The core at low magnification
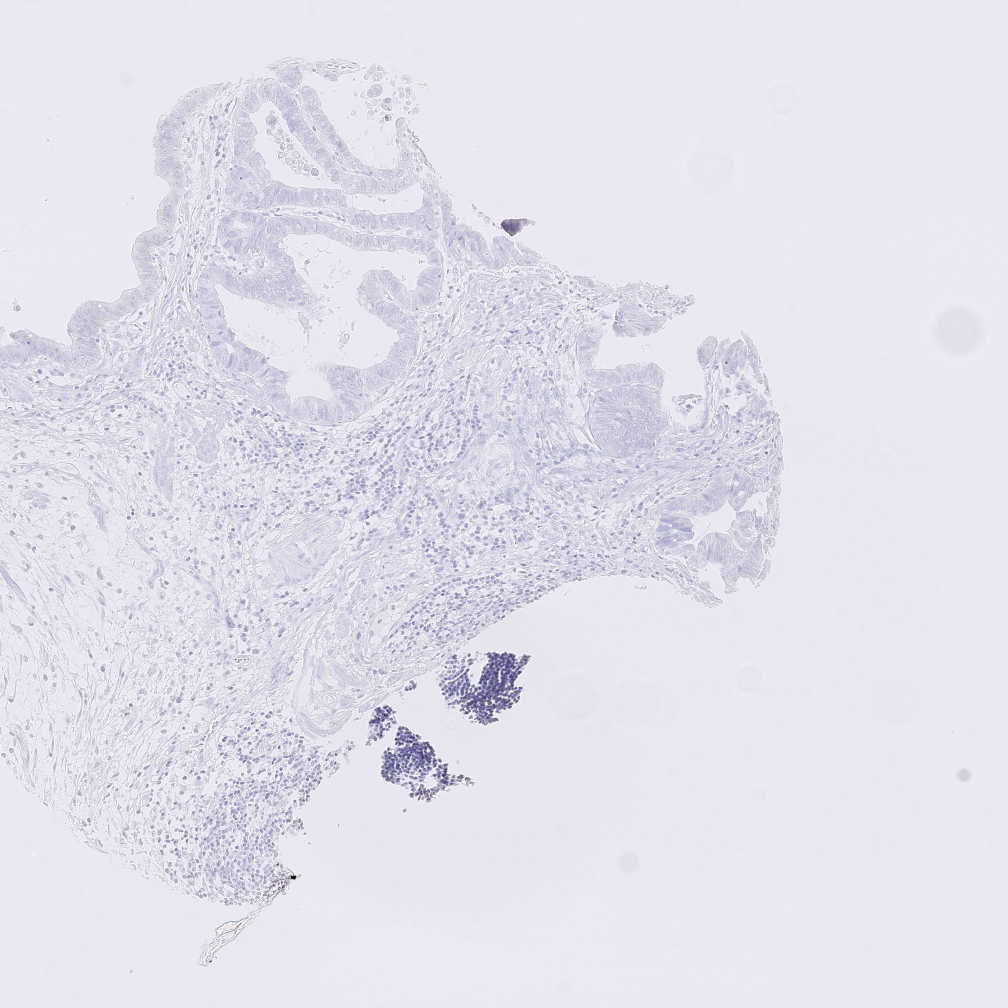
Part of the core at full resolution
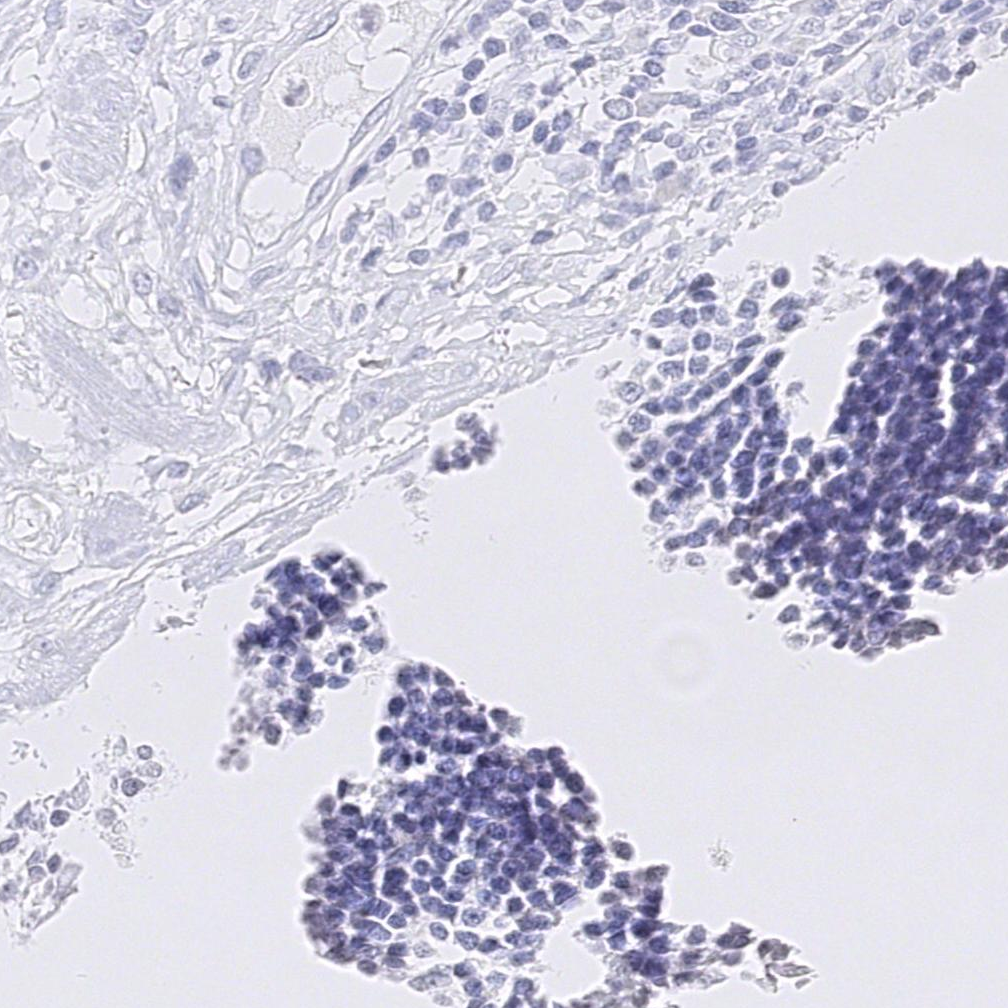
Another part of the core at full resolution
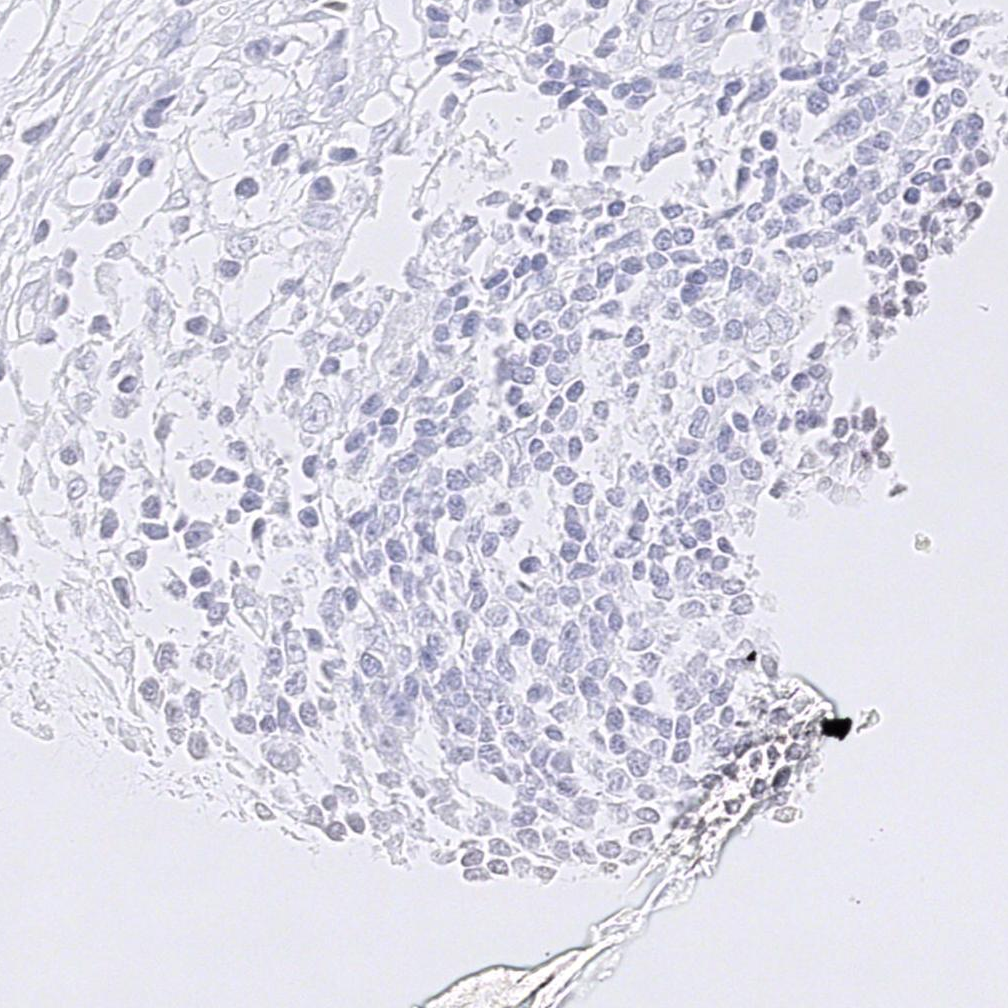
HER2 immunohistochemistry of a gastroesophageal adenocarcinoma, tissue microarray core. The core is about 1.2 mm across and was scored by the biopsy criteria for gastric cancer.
{"her2_ihc_score": "0", "interpretation": "negative"}